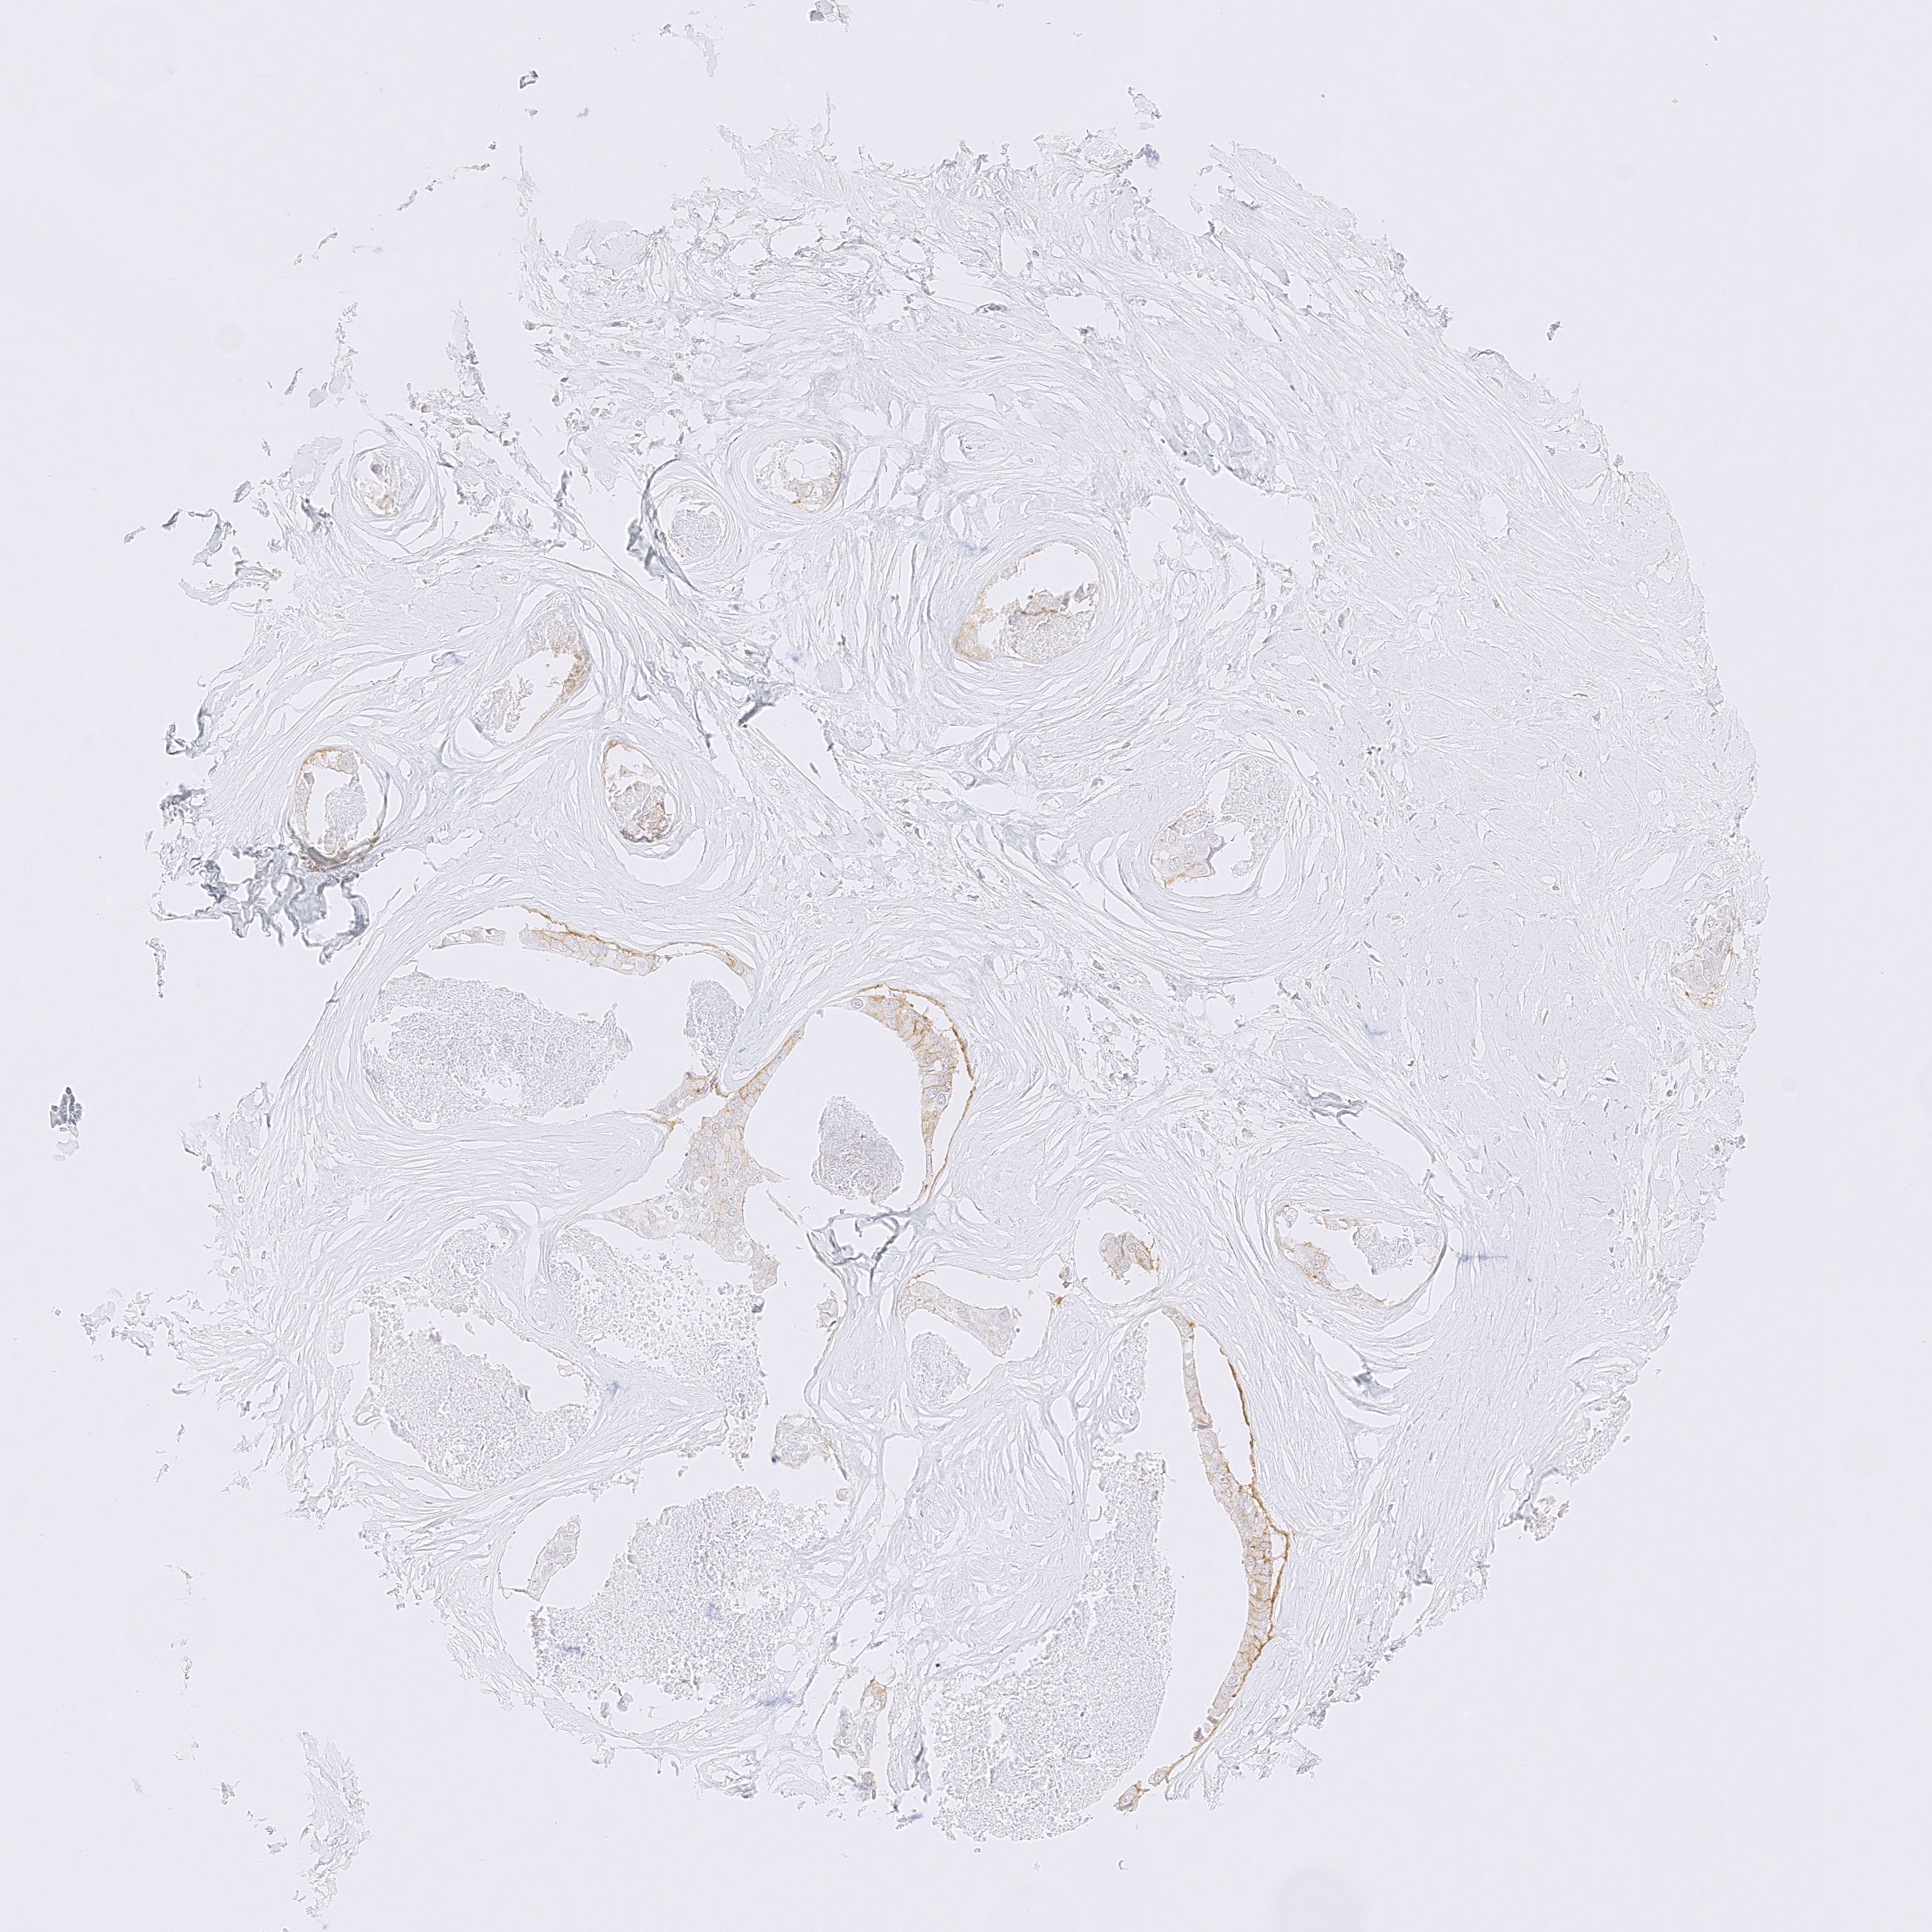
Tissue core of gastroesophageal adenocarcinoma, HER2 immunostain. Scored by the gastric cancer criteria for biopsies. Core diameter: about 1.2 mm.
Score 1+, which is negative.